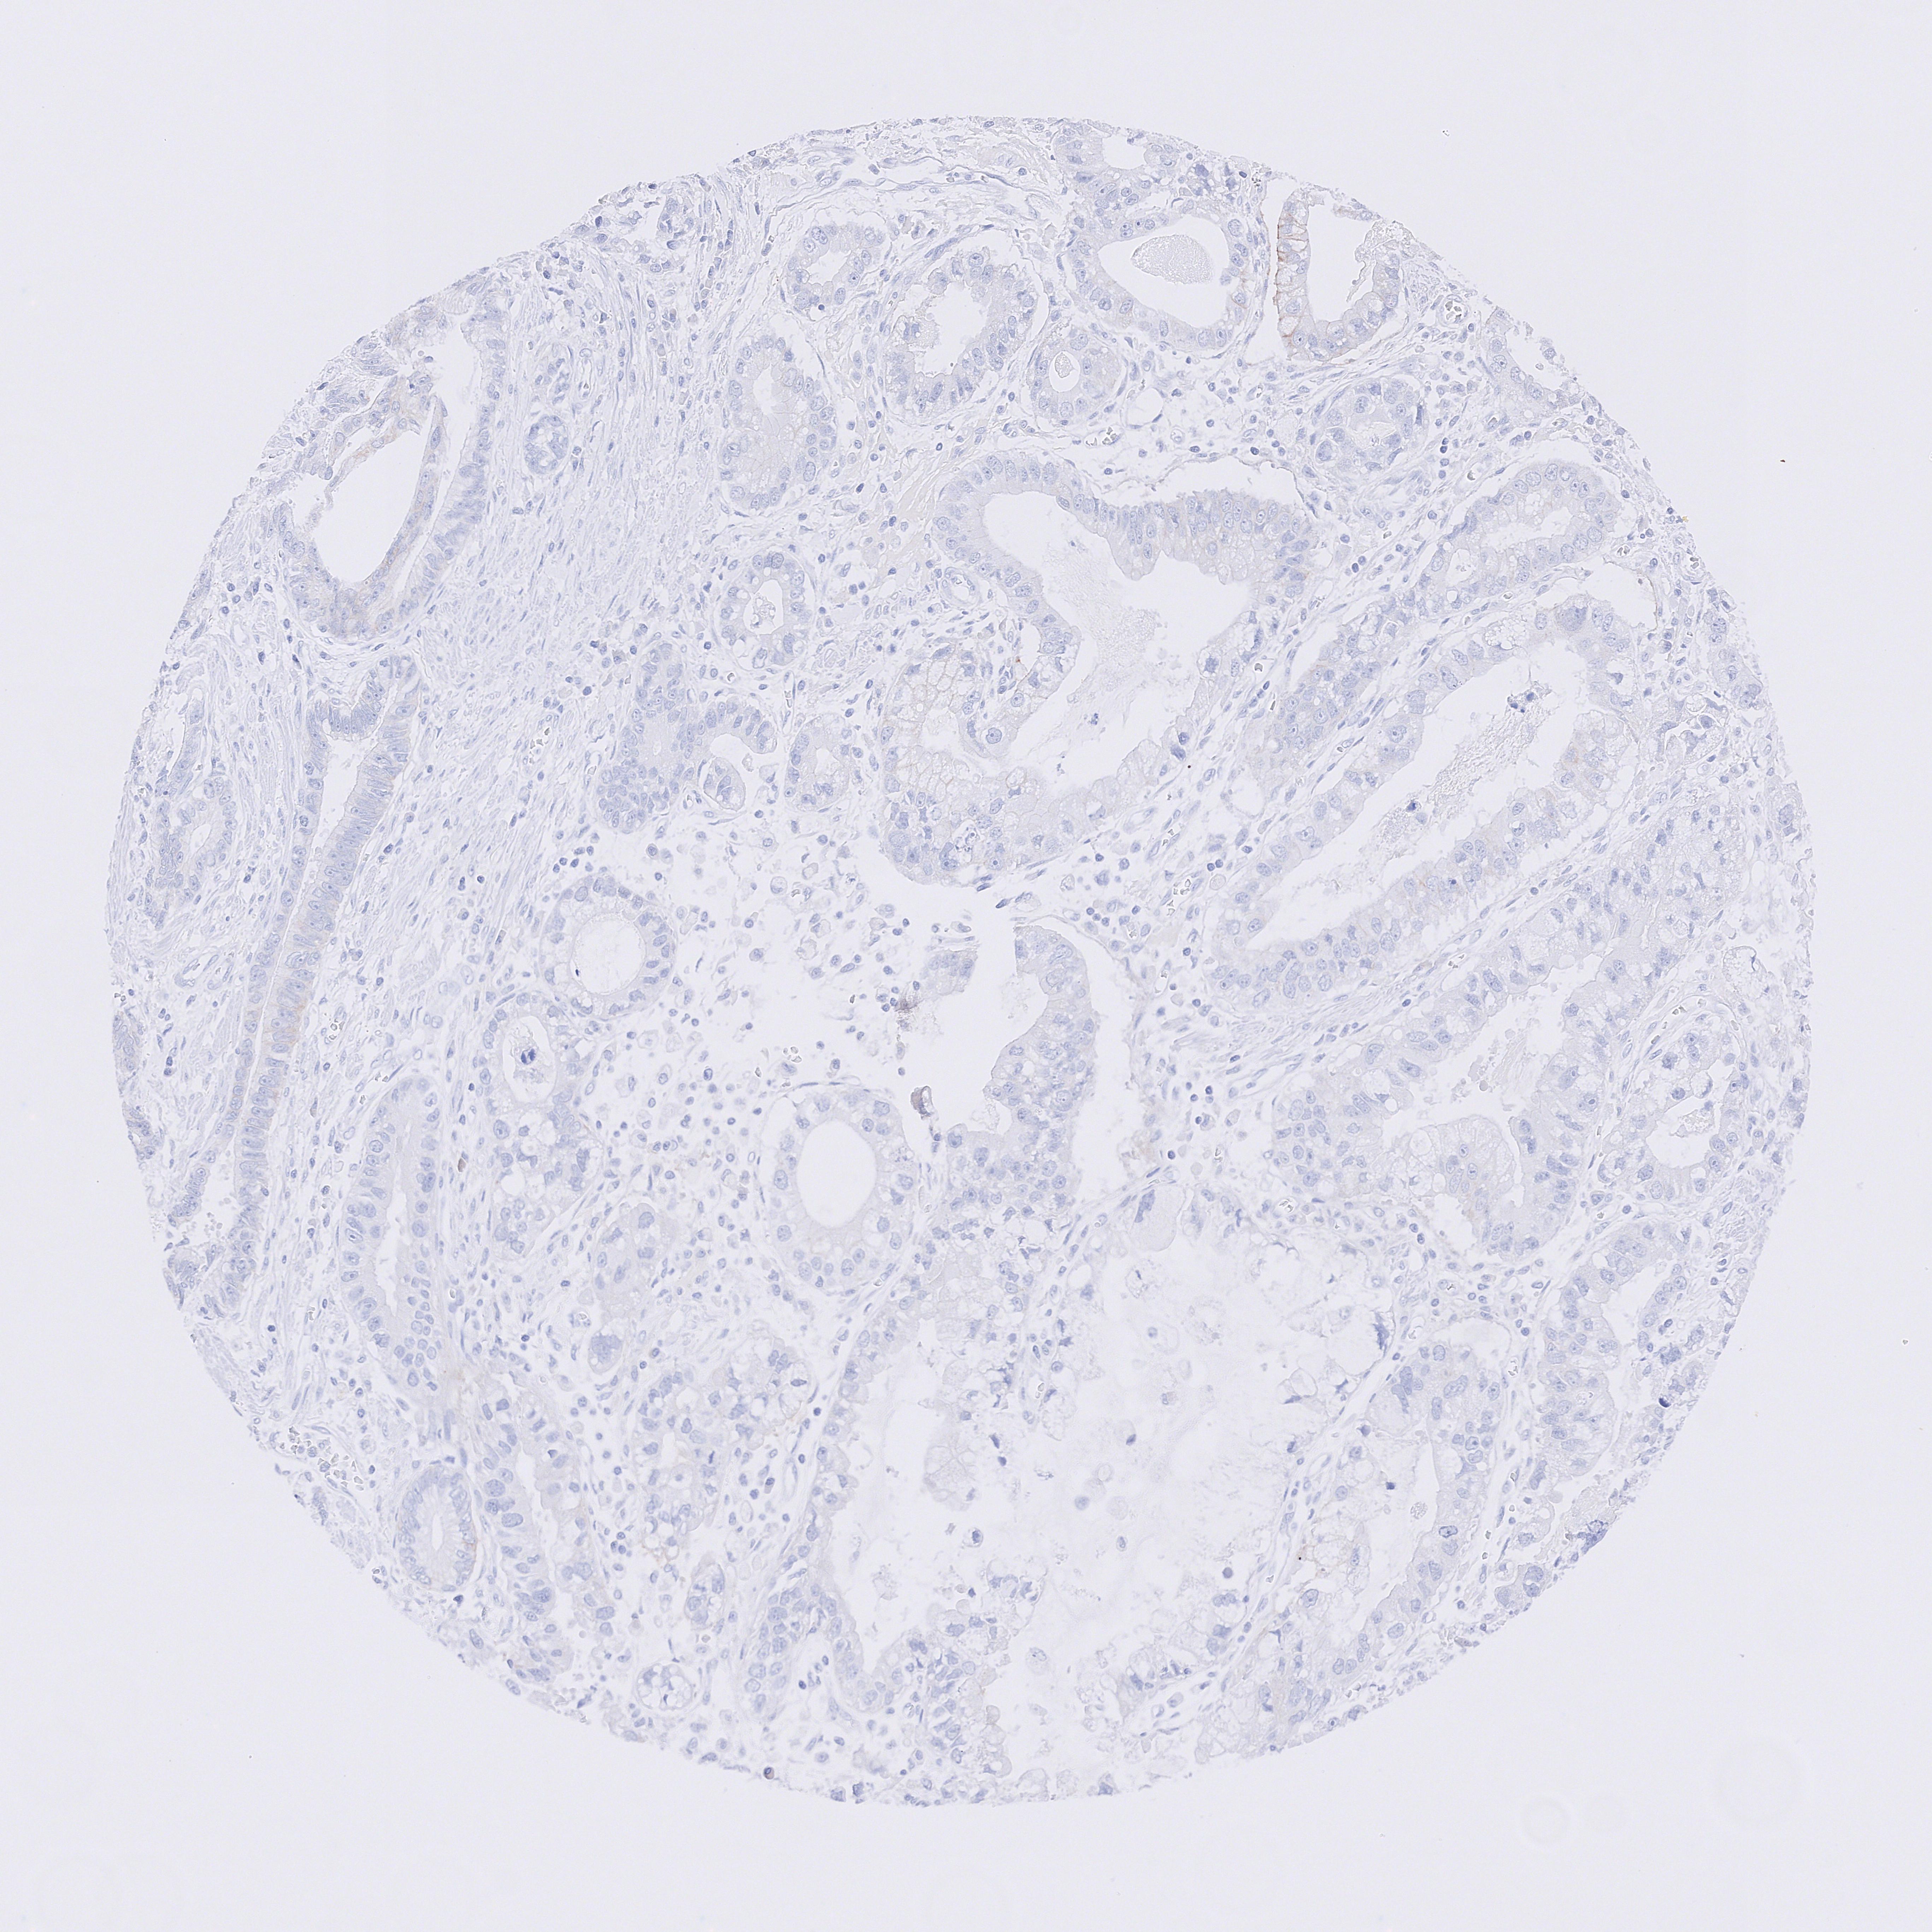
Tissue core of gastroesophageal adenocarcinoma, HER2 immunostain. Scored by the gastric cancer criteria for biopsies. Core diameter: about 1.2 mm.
HER2 IHC score 0, negative.